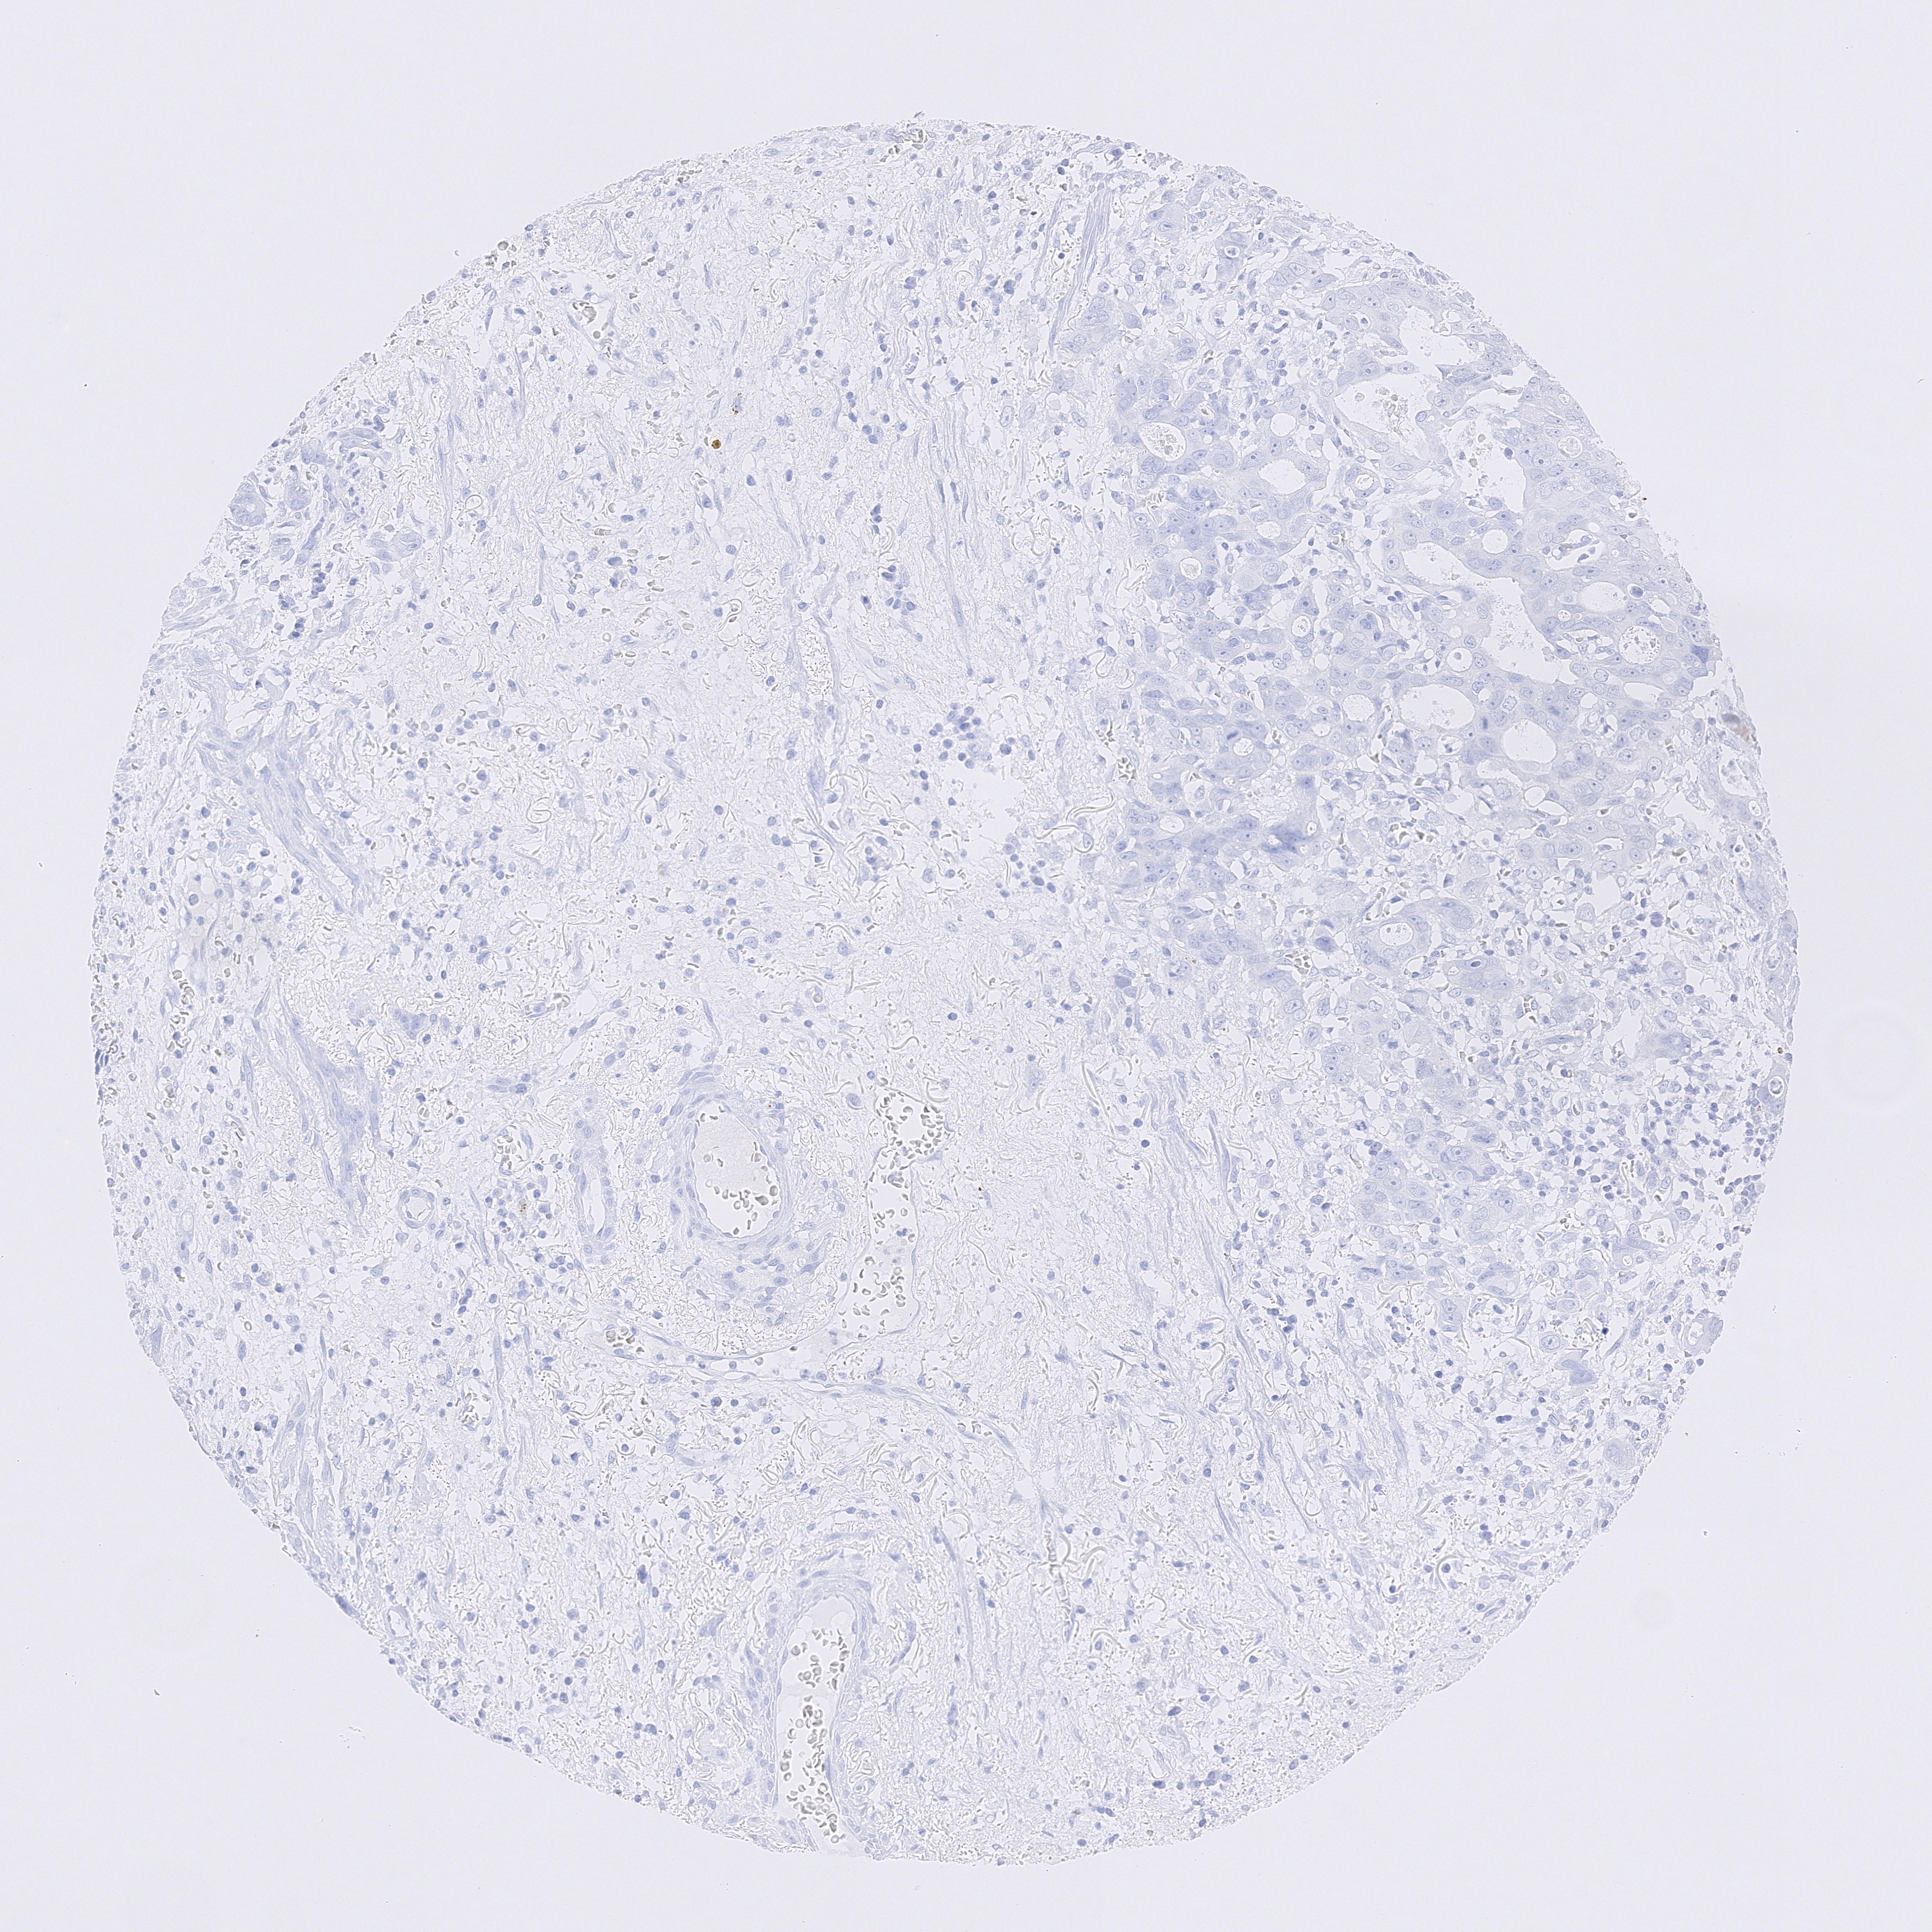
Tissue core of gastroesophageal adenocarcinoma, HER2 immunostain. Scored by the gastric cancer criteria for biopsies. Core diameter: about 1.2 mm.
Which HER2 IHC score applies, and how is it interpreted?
IHC score: 0 (negative).